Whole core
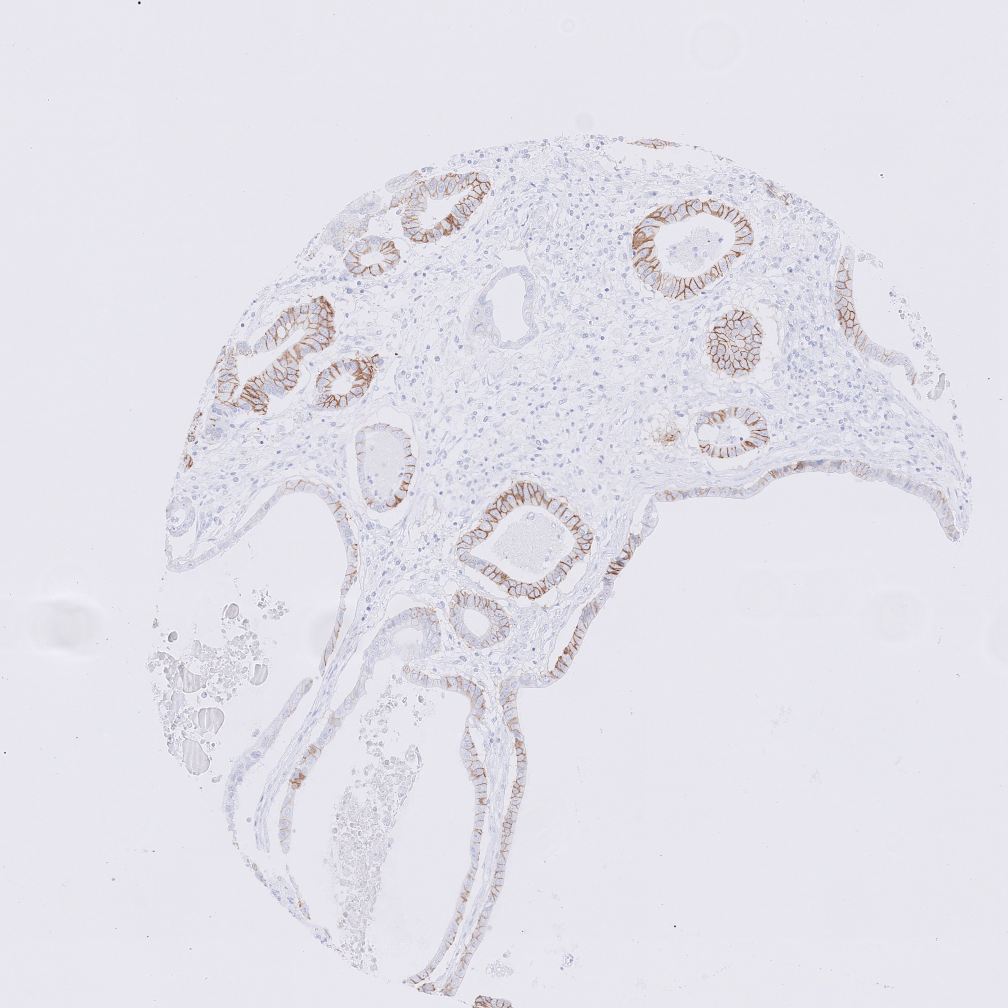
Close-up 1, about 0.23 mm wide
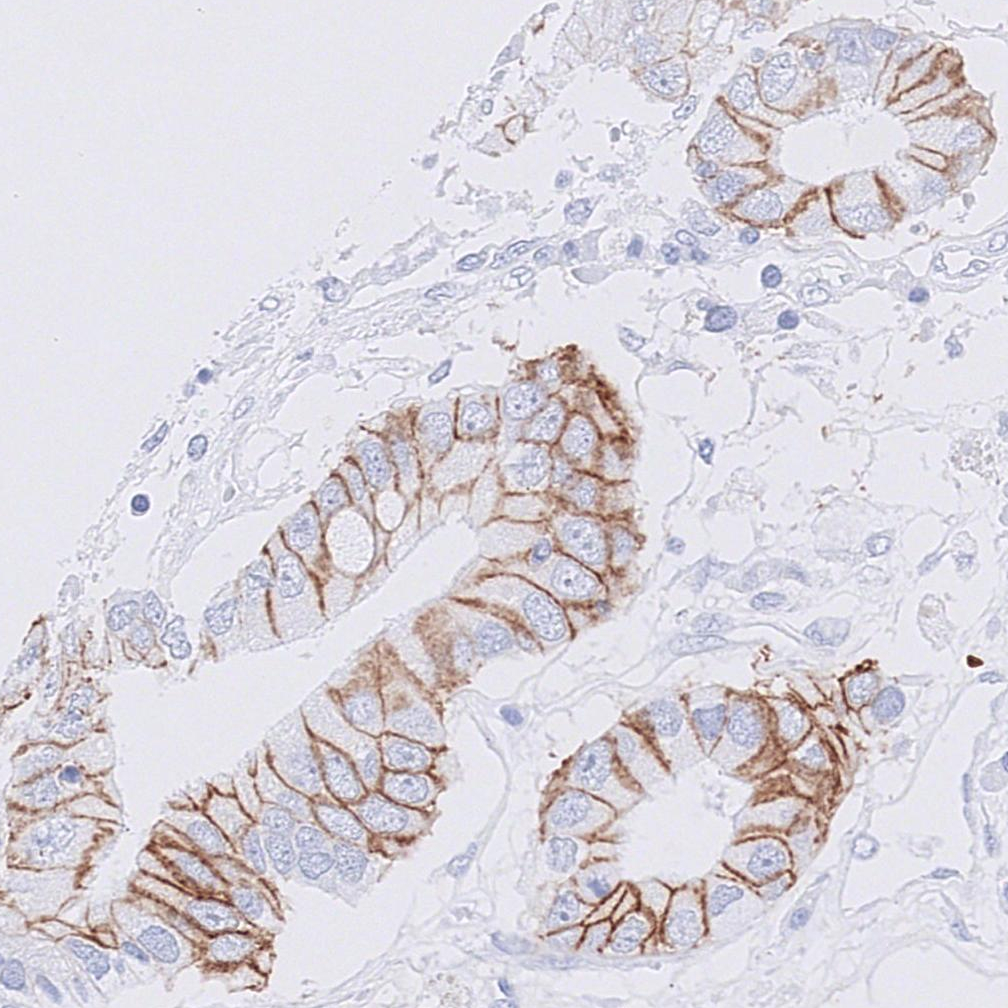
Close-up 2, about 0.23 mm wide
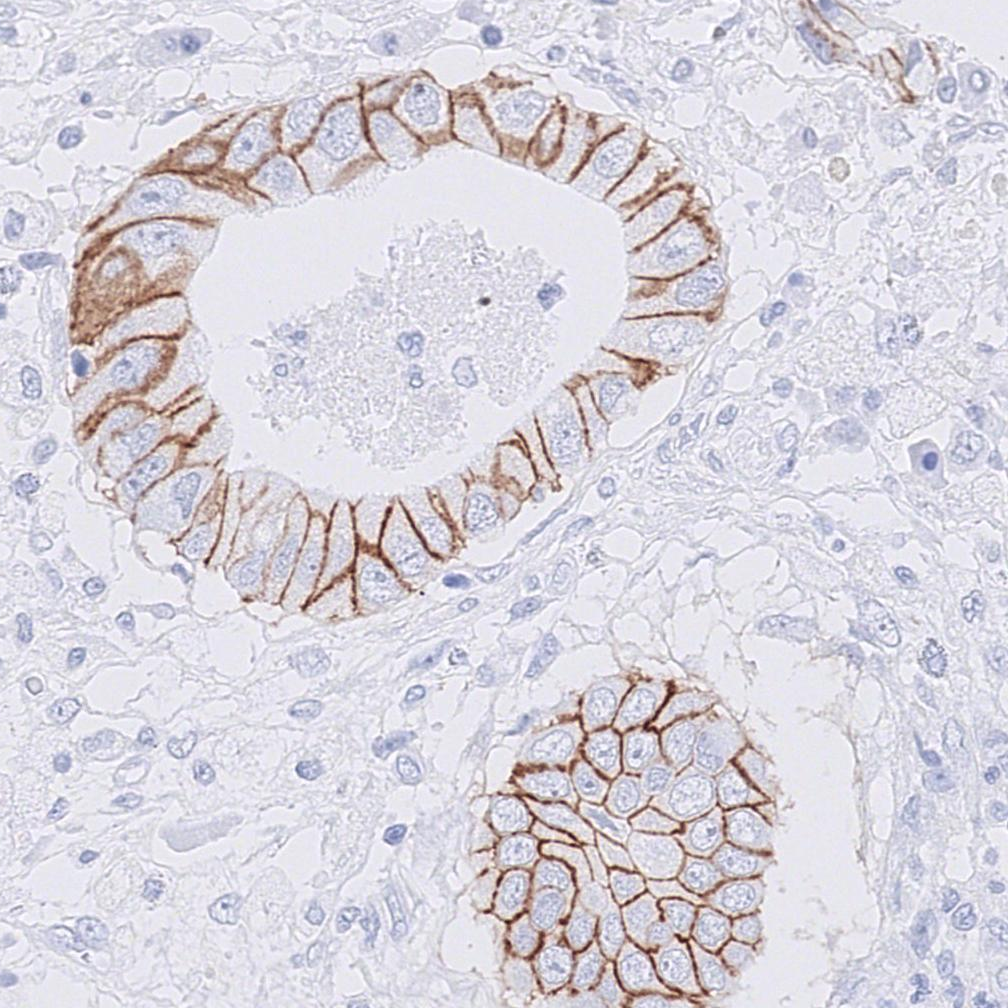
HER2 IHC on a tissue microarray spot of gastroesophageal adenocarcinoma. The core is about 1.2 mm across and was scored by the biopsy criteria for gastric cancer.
IHC score: 3+
Interpretation: positive